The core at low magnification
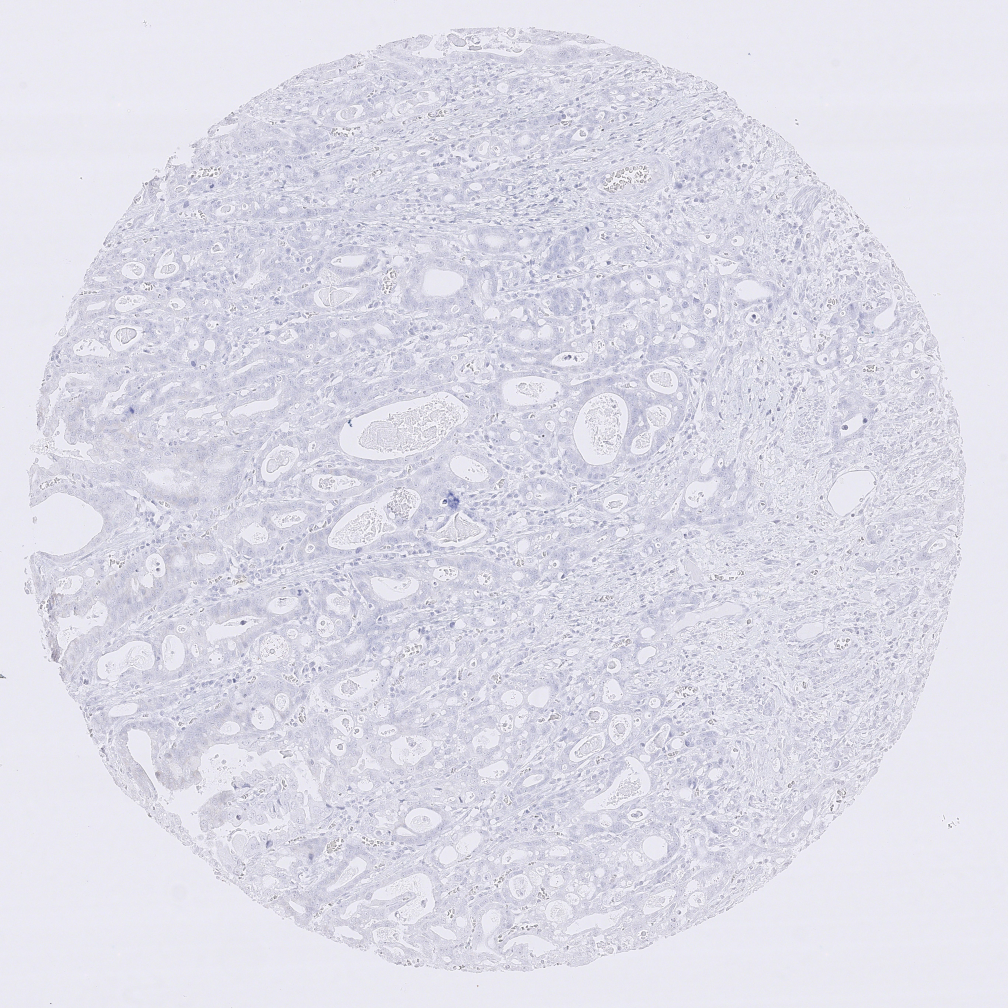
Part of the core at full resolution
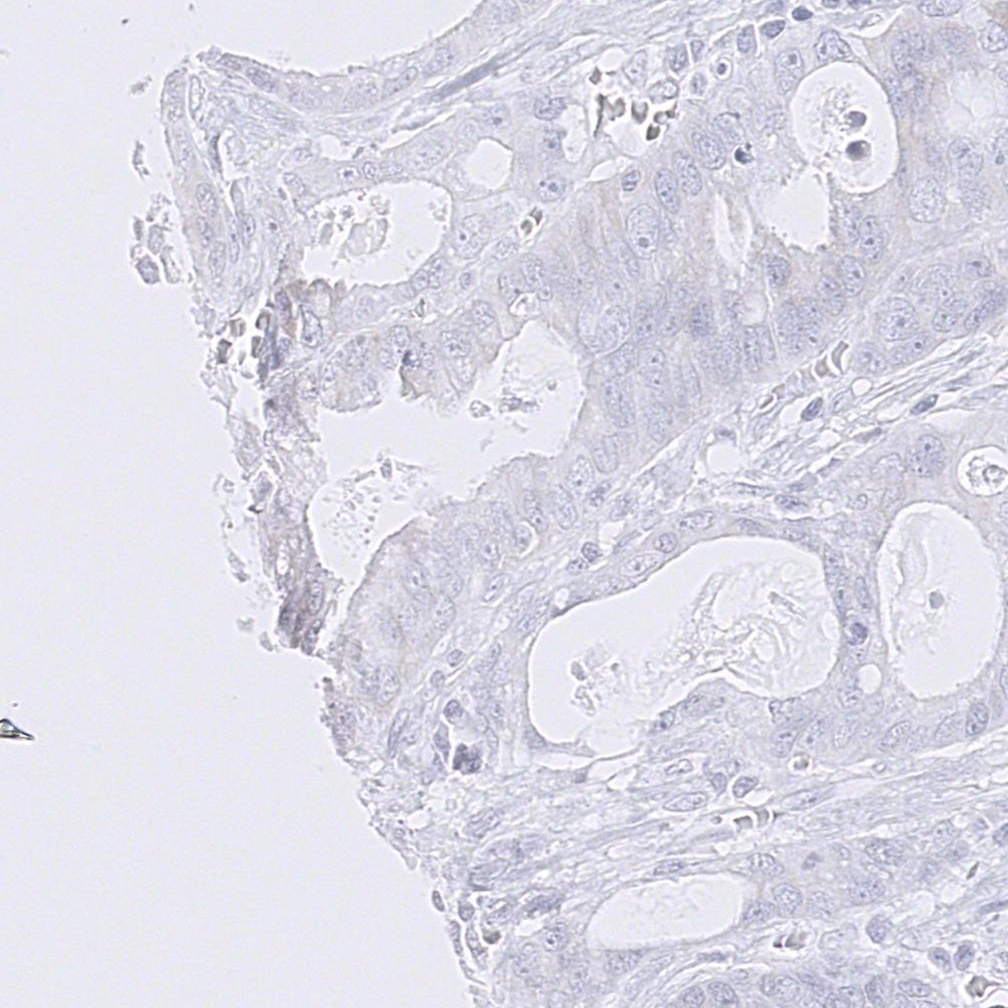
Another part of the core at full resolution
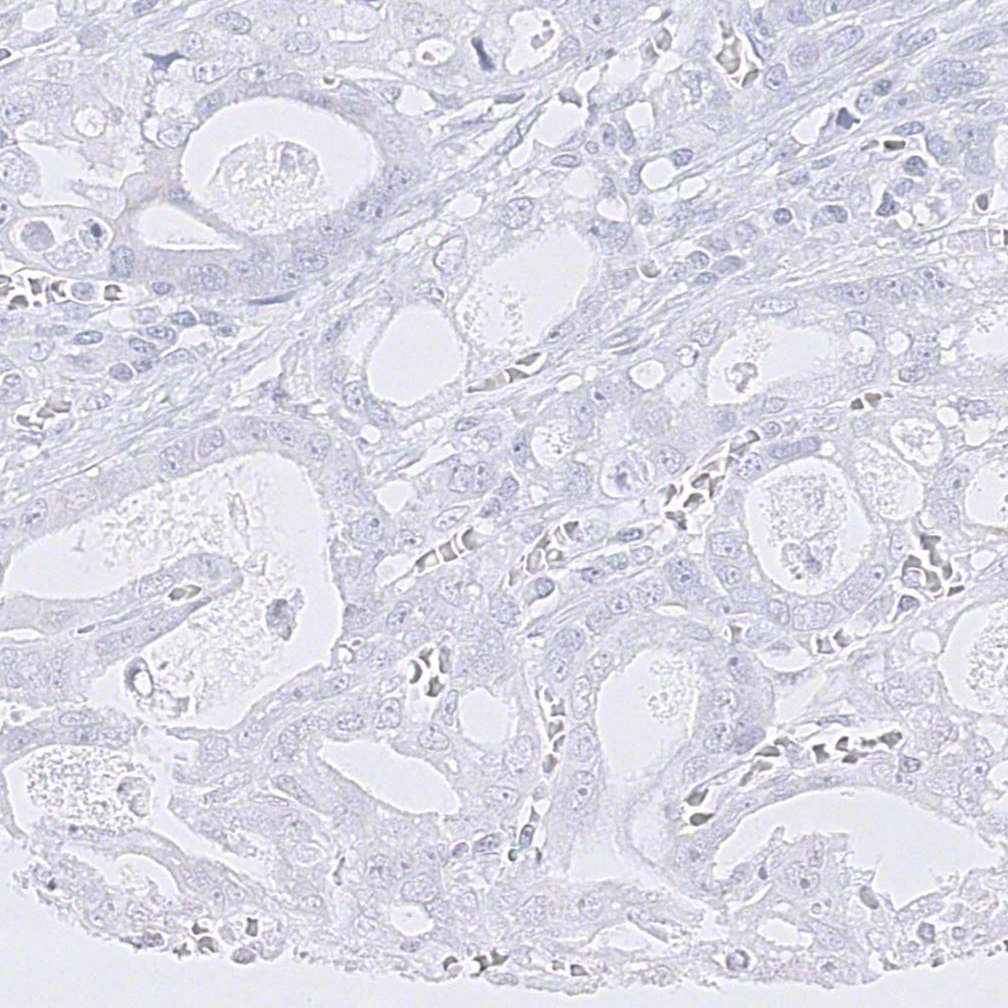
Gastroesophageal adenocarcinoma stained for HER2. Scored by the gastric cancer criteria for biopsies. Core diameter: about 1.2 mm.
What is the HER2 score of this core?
HER2 score: 0 (negative).